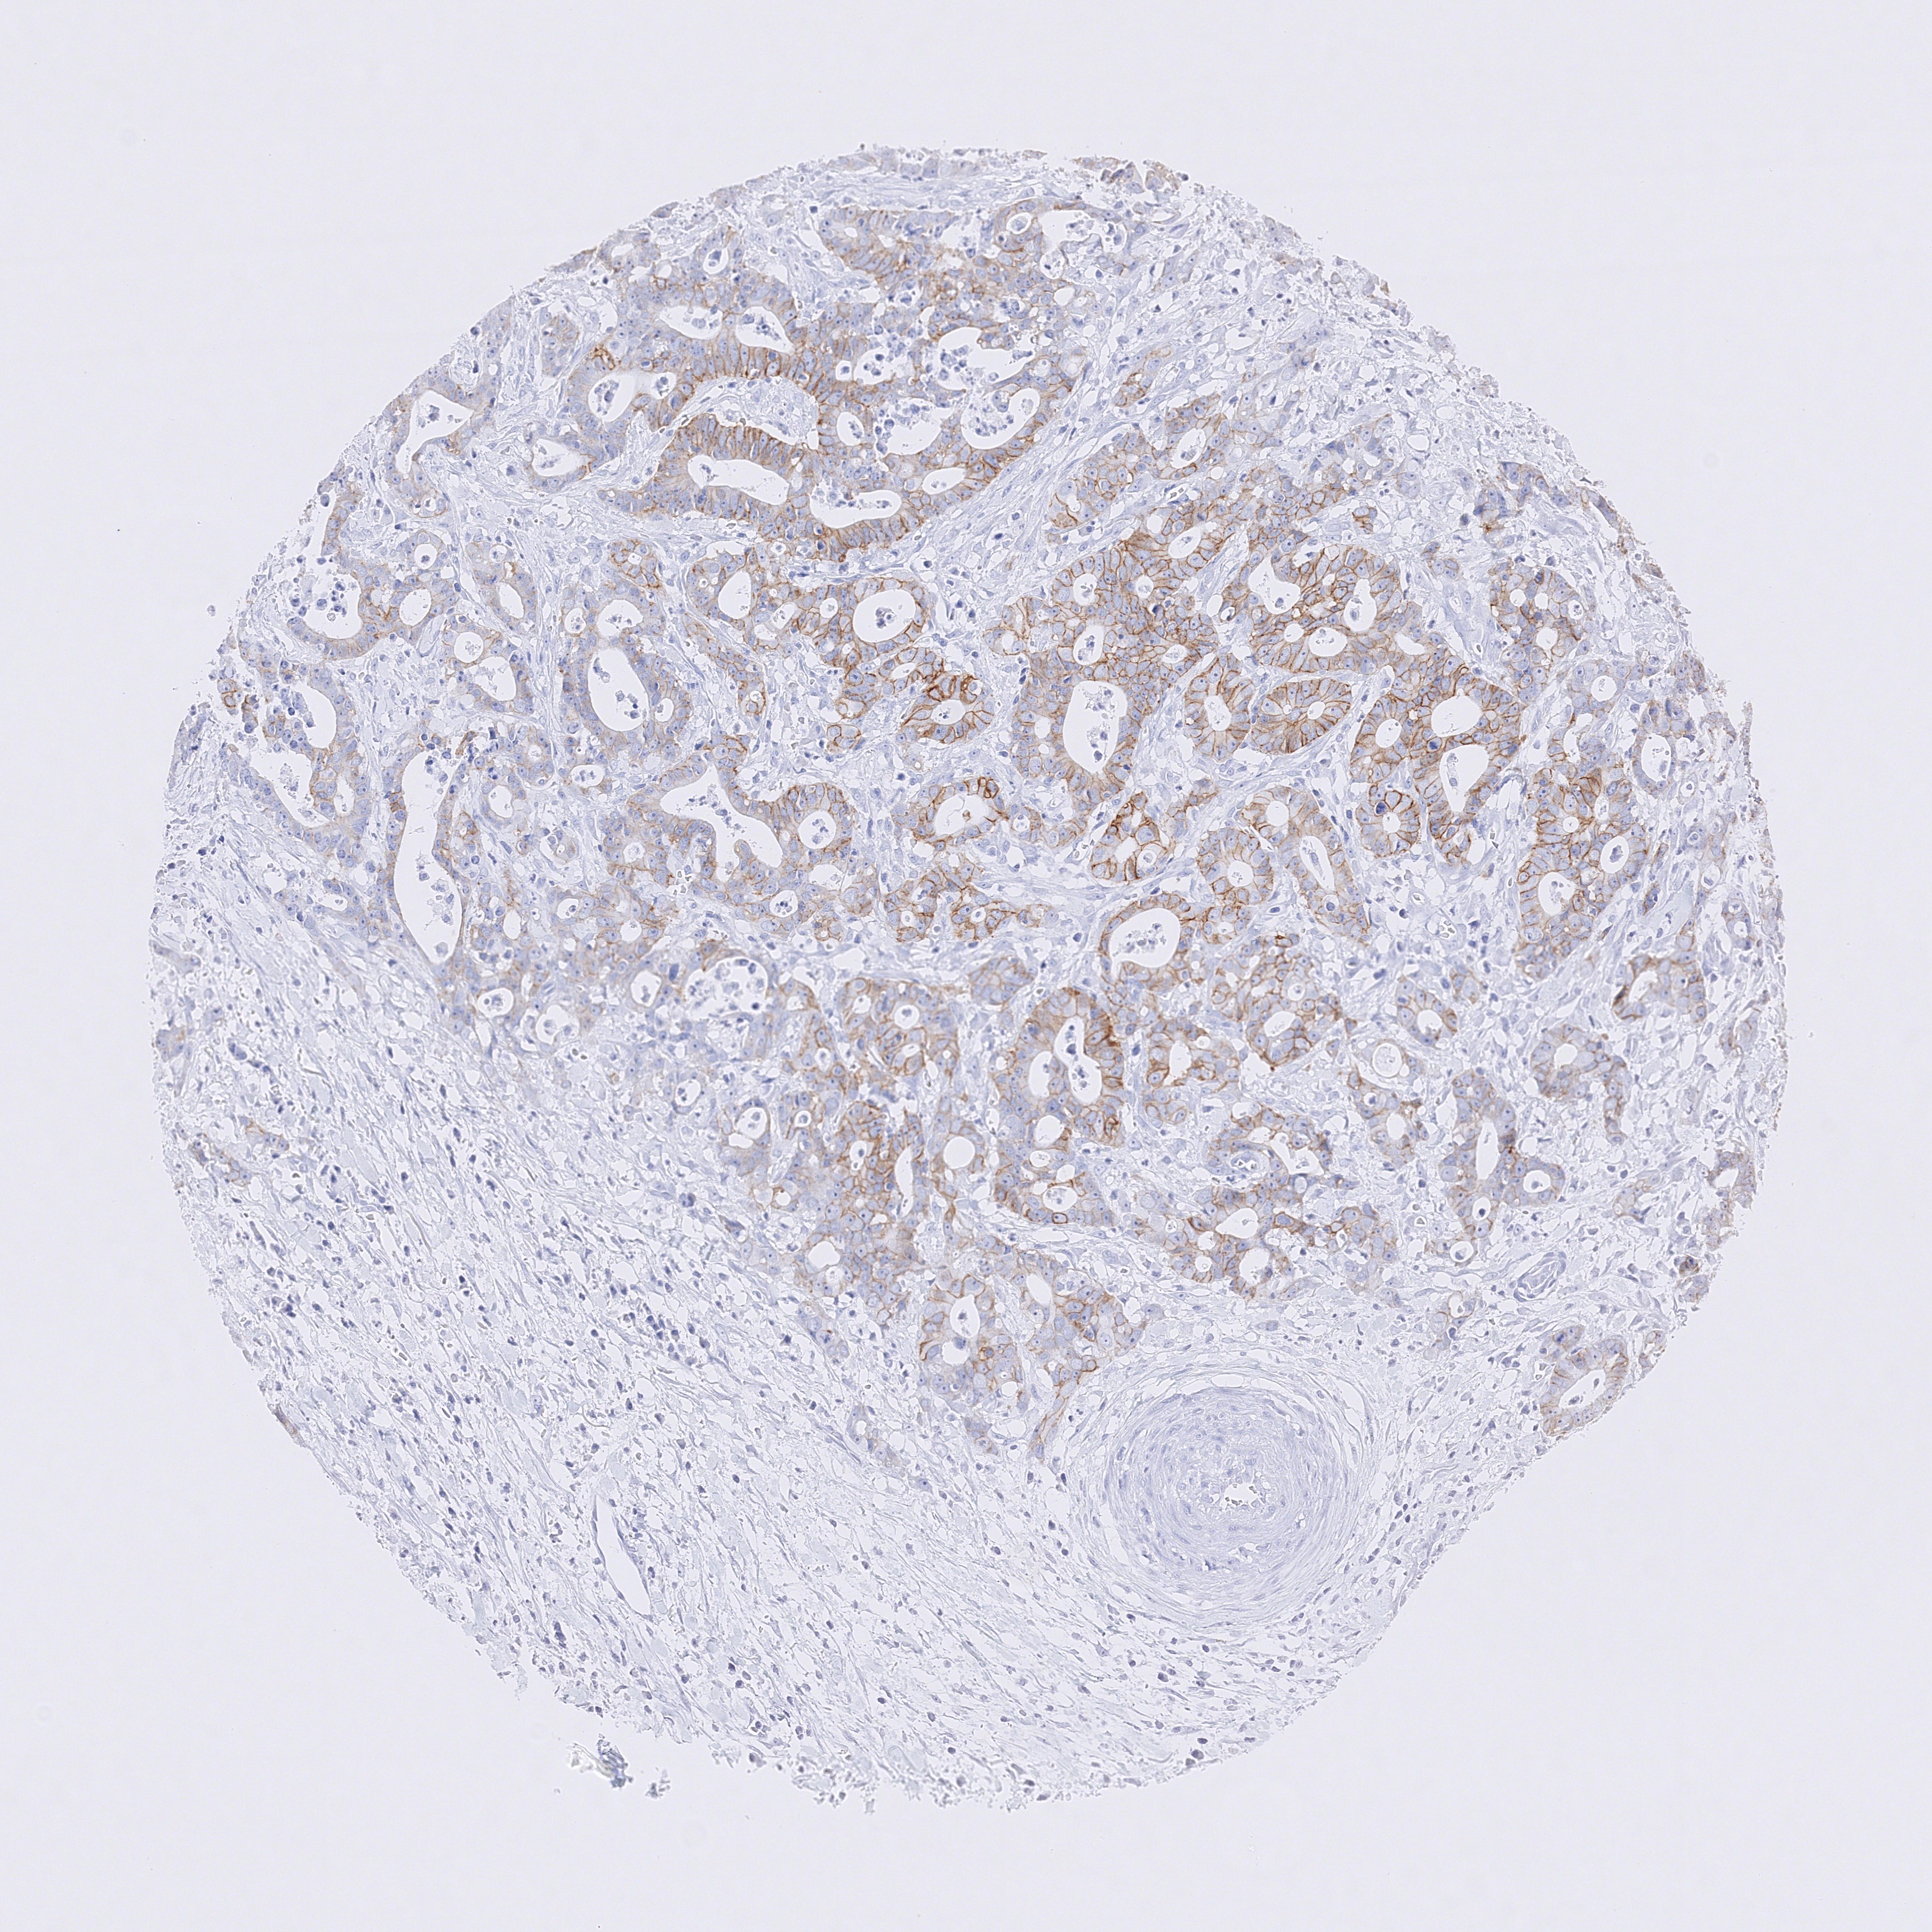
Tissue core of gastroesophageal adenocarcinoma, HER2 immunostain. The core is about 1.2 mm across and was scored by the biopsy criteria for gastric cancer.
Score 2+, which is equivocal.
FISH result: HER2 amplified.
Final HER2 status: positive.